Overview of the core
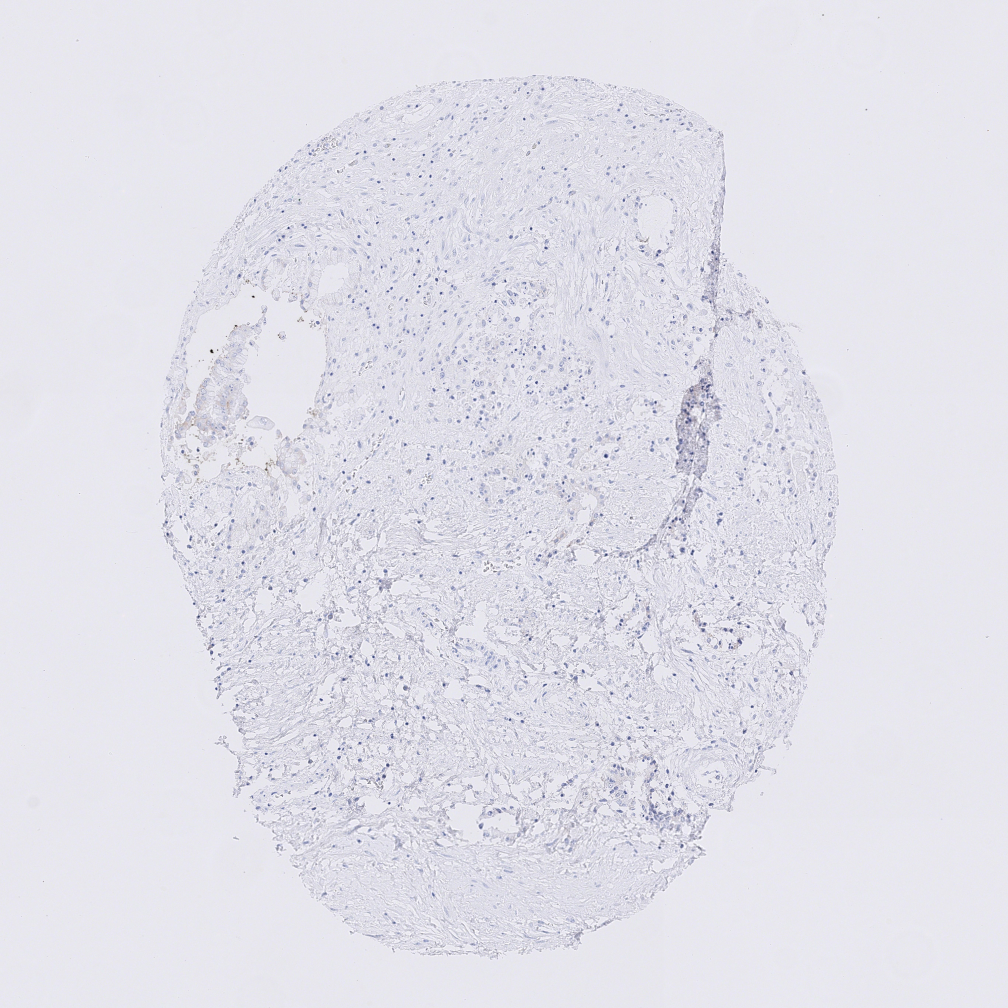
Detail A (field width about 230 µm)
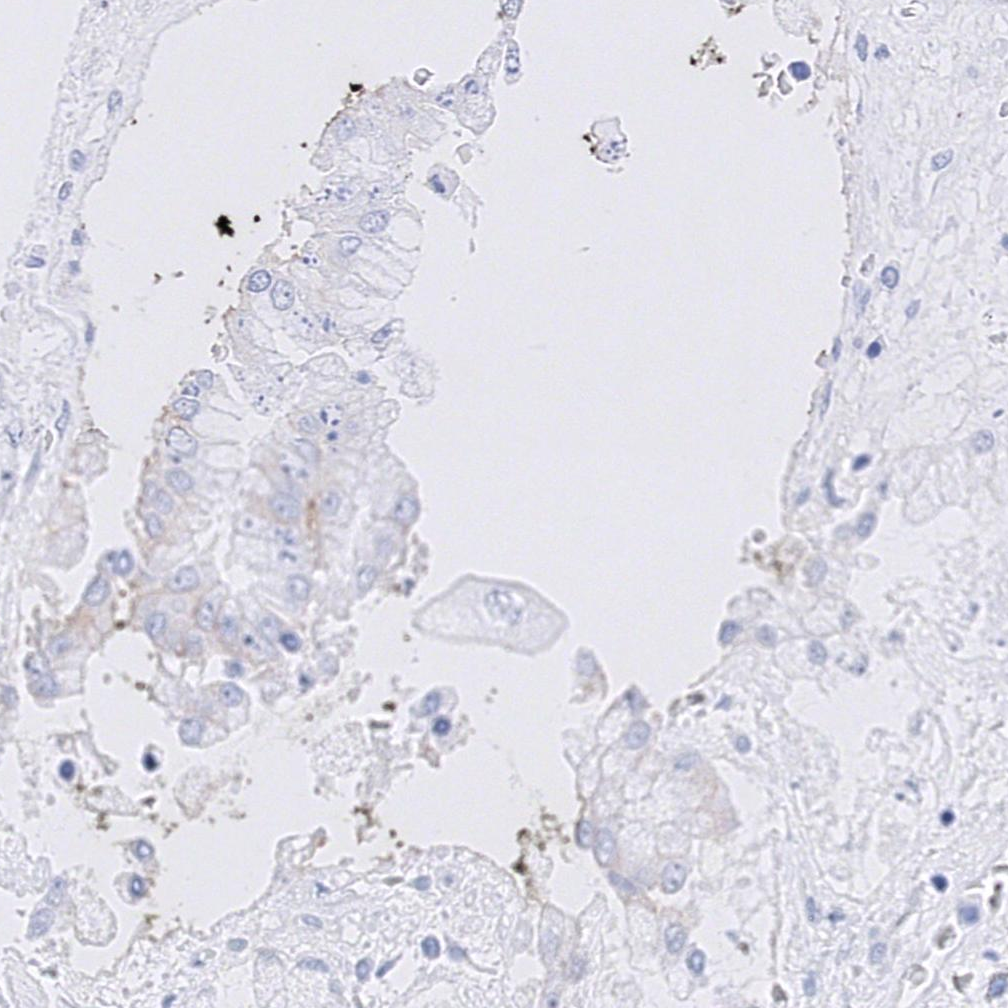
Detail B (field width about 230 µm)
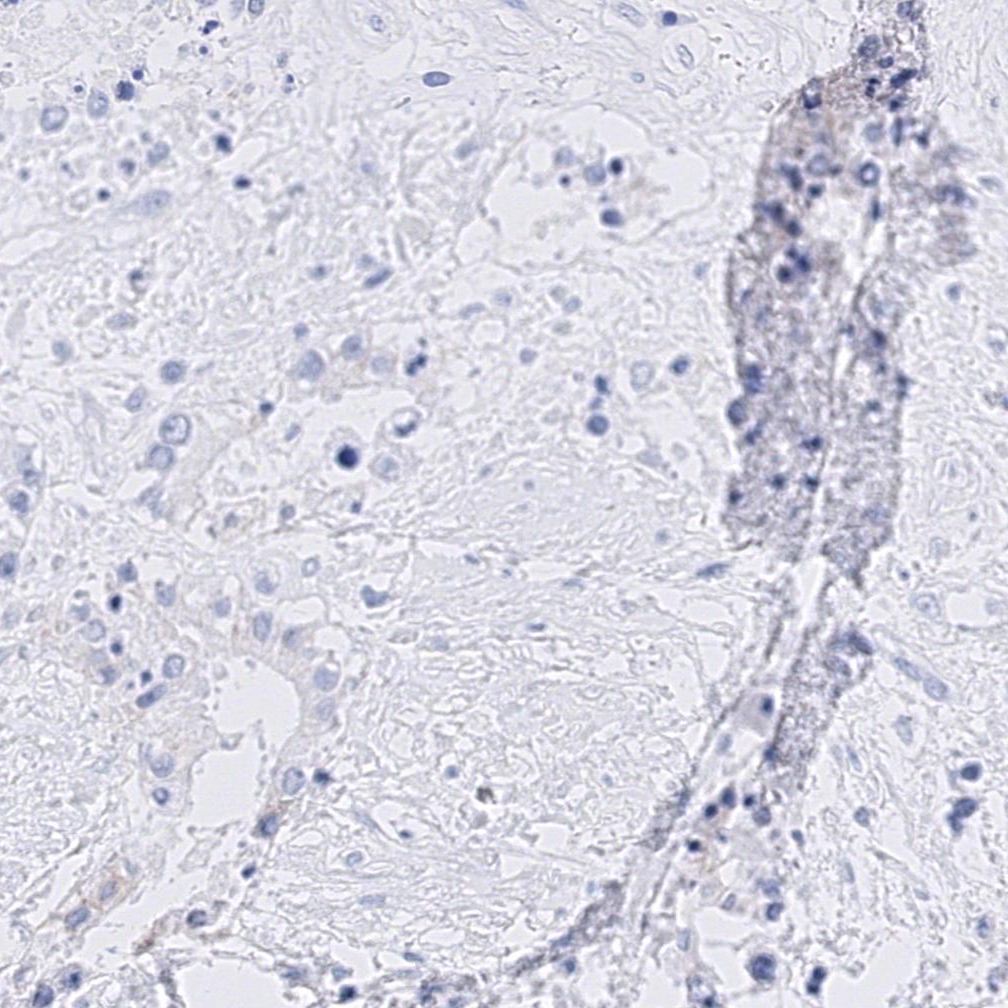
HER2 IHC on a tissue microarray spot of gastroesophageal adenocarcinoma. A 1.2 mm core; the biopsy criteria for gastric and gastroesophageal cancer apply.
IHC score: 0
Interpretation: negative